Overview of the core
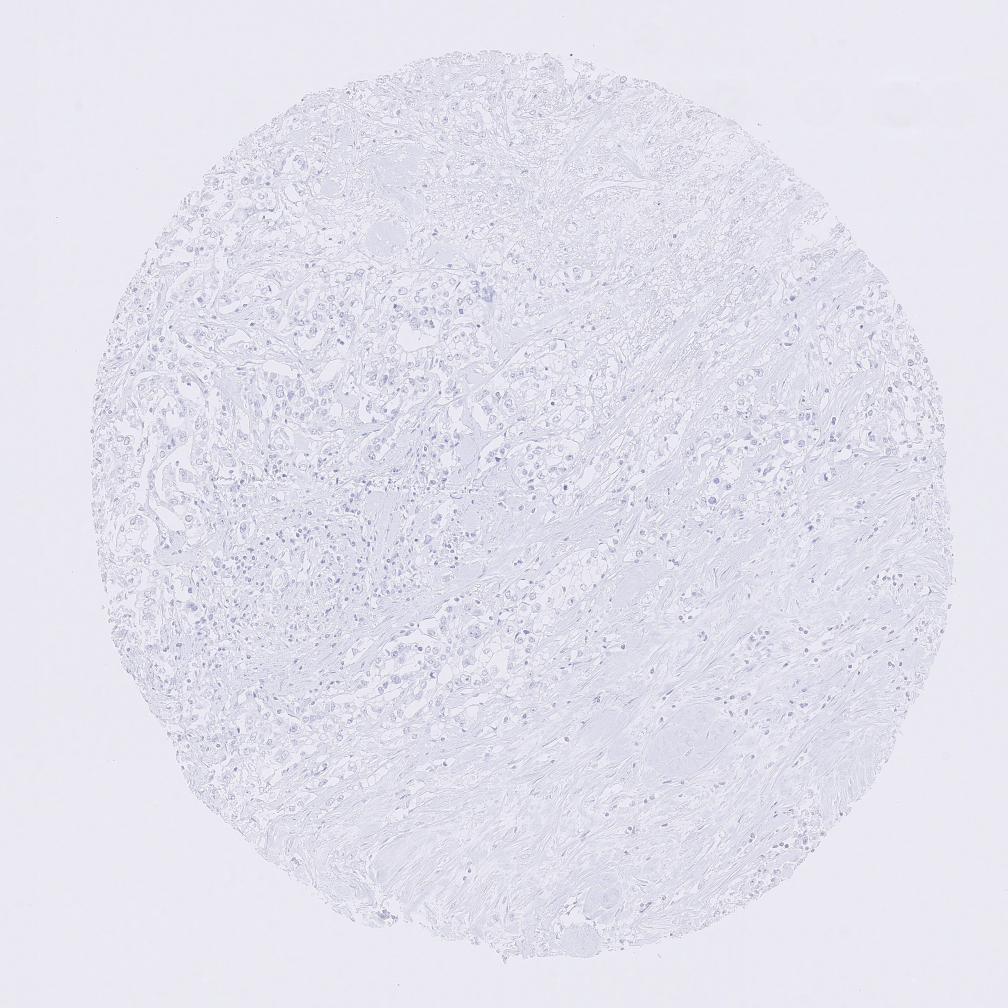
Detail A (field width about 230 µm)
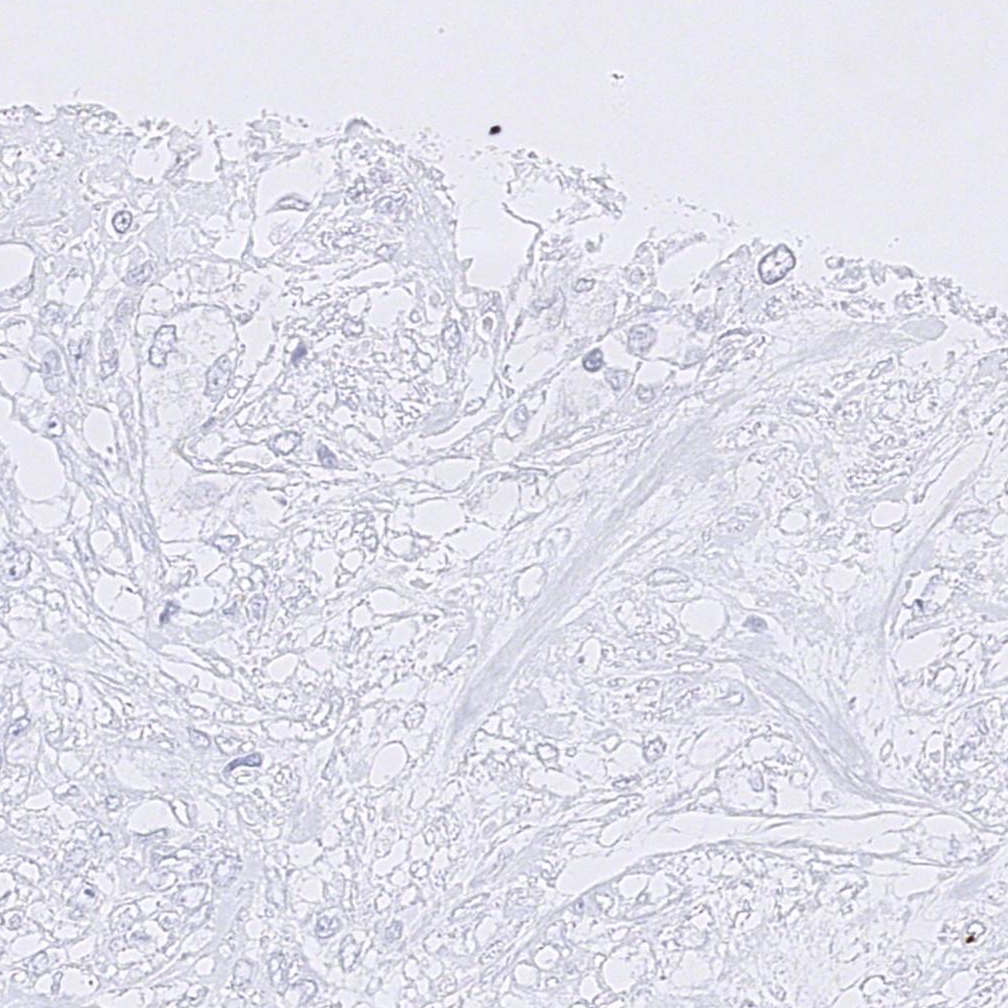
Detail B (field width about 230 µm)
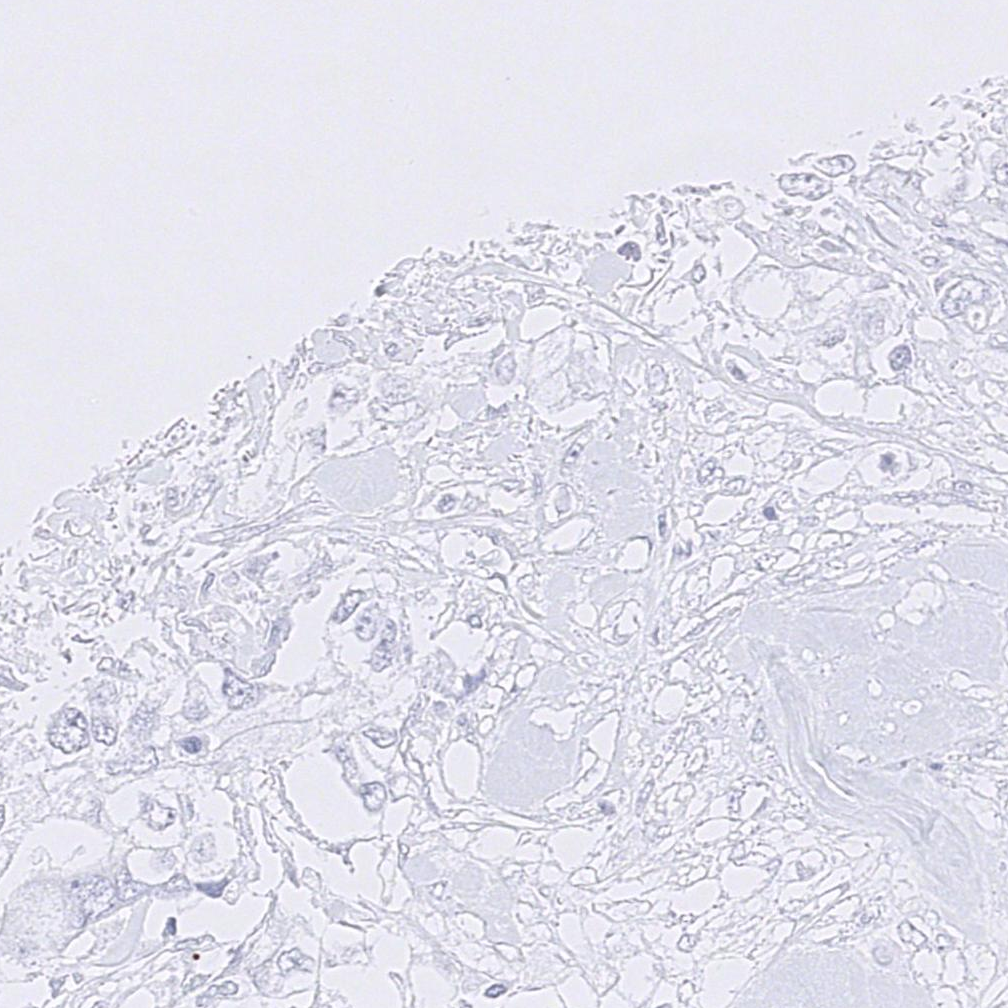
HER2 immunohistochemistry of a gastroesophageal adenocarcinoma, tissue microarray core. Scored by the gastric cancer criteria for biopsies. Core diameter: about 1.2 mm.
HER2 IHC score: 0 (negative).